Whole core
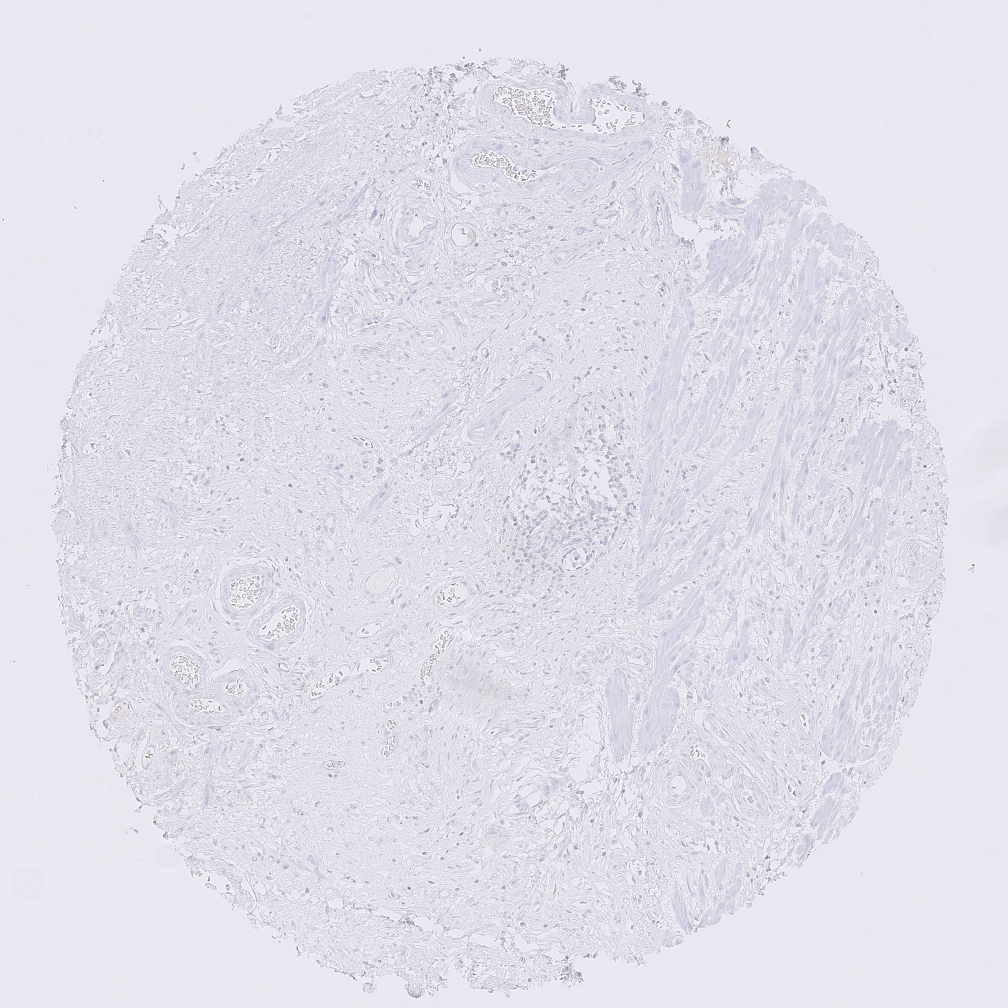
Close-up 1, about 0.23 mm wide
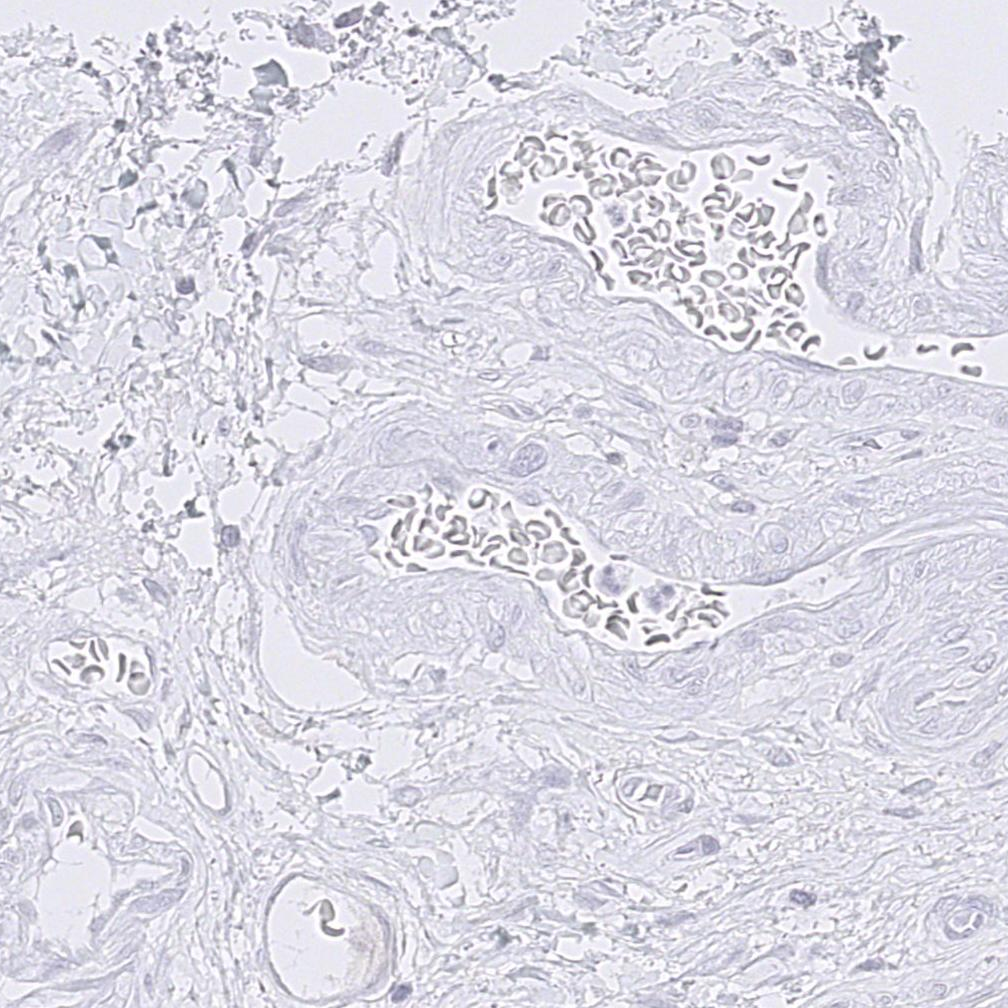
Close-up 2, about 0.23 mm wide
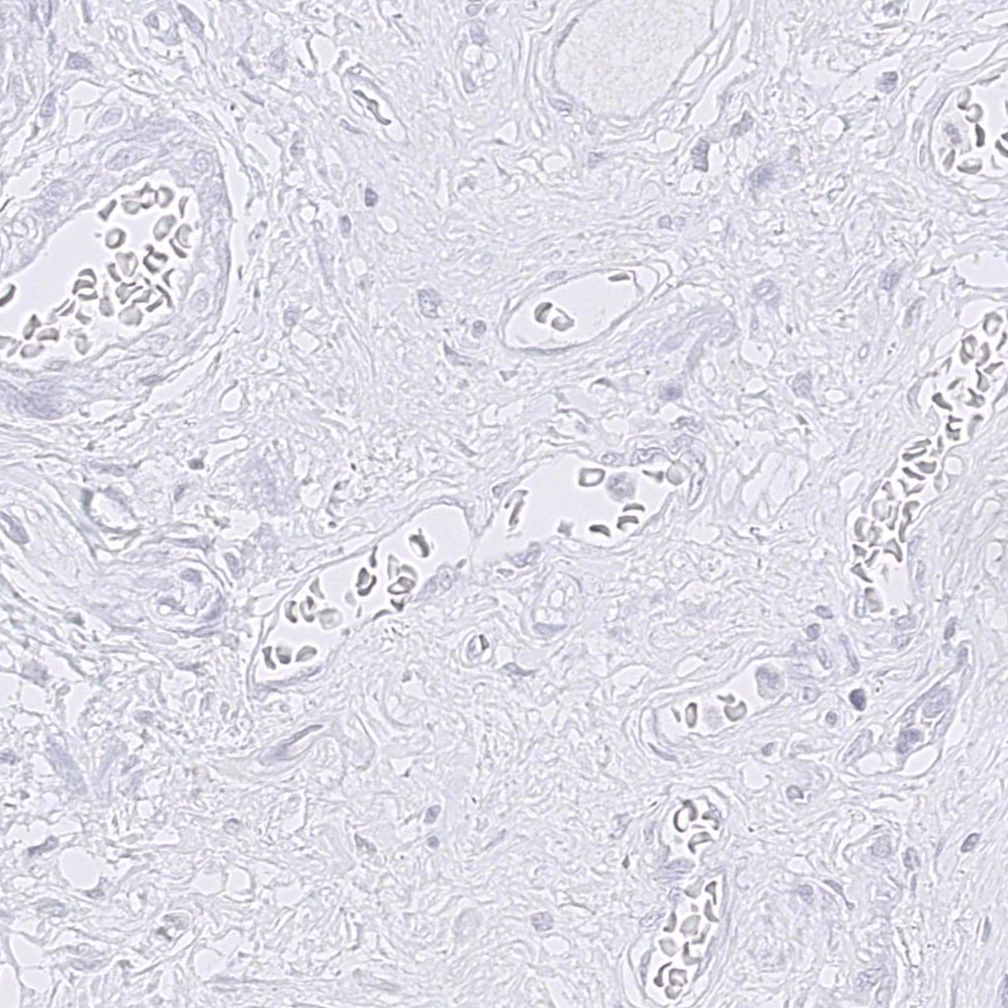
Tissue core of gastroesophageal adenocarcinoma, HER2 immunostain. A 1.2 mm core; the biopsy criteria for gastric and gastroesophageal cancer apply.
HER2 IHC score: 0
Interpretation: negative